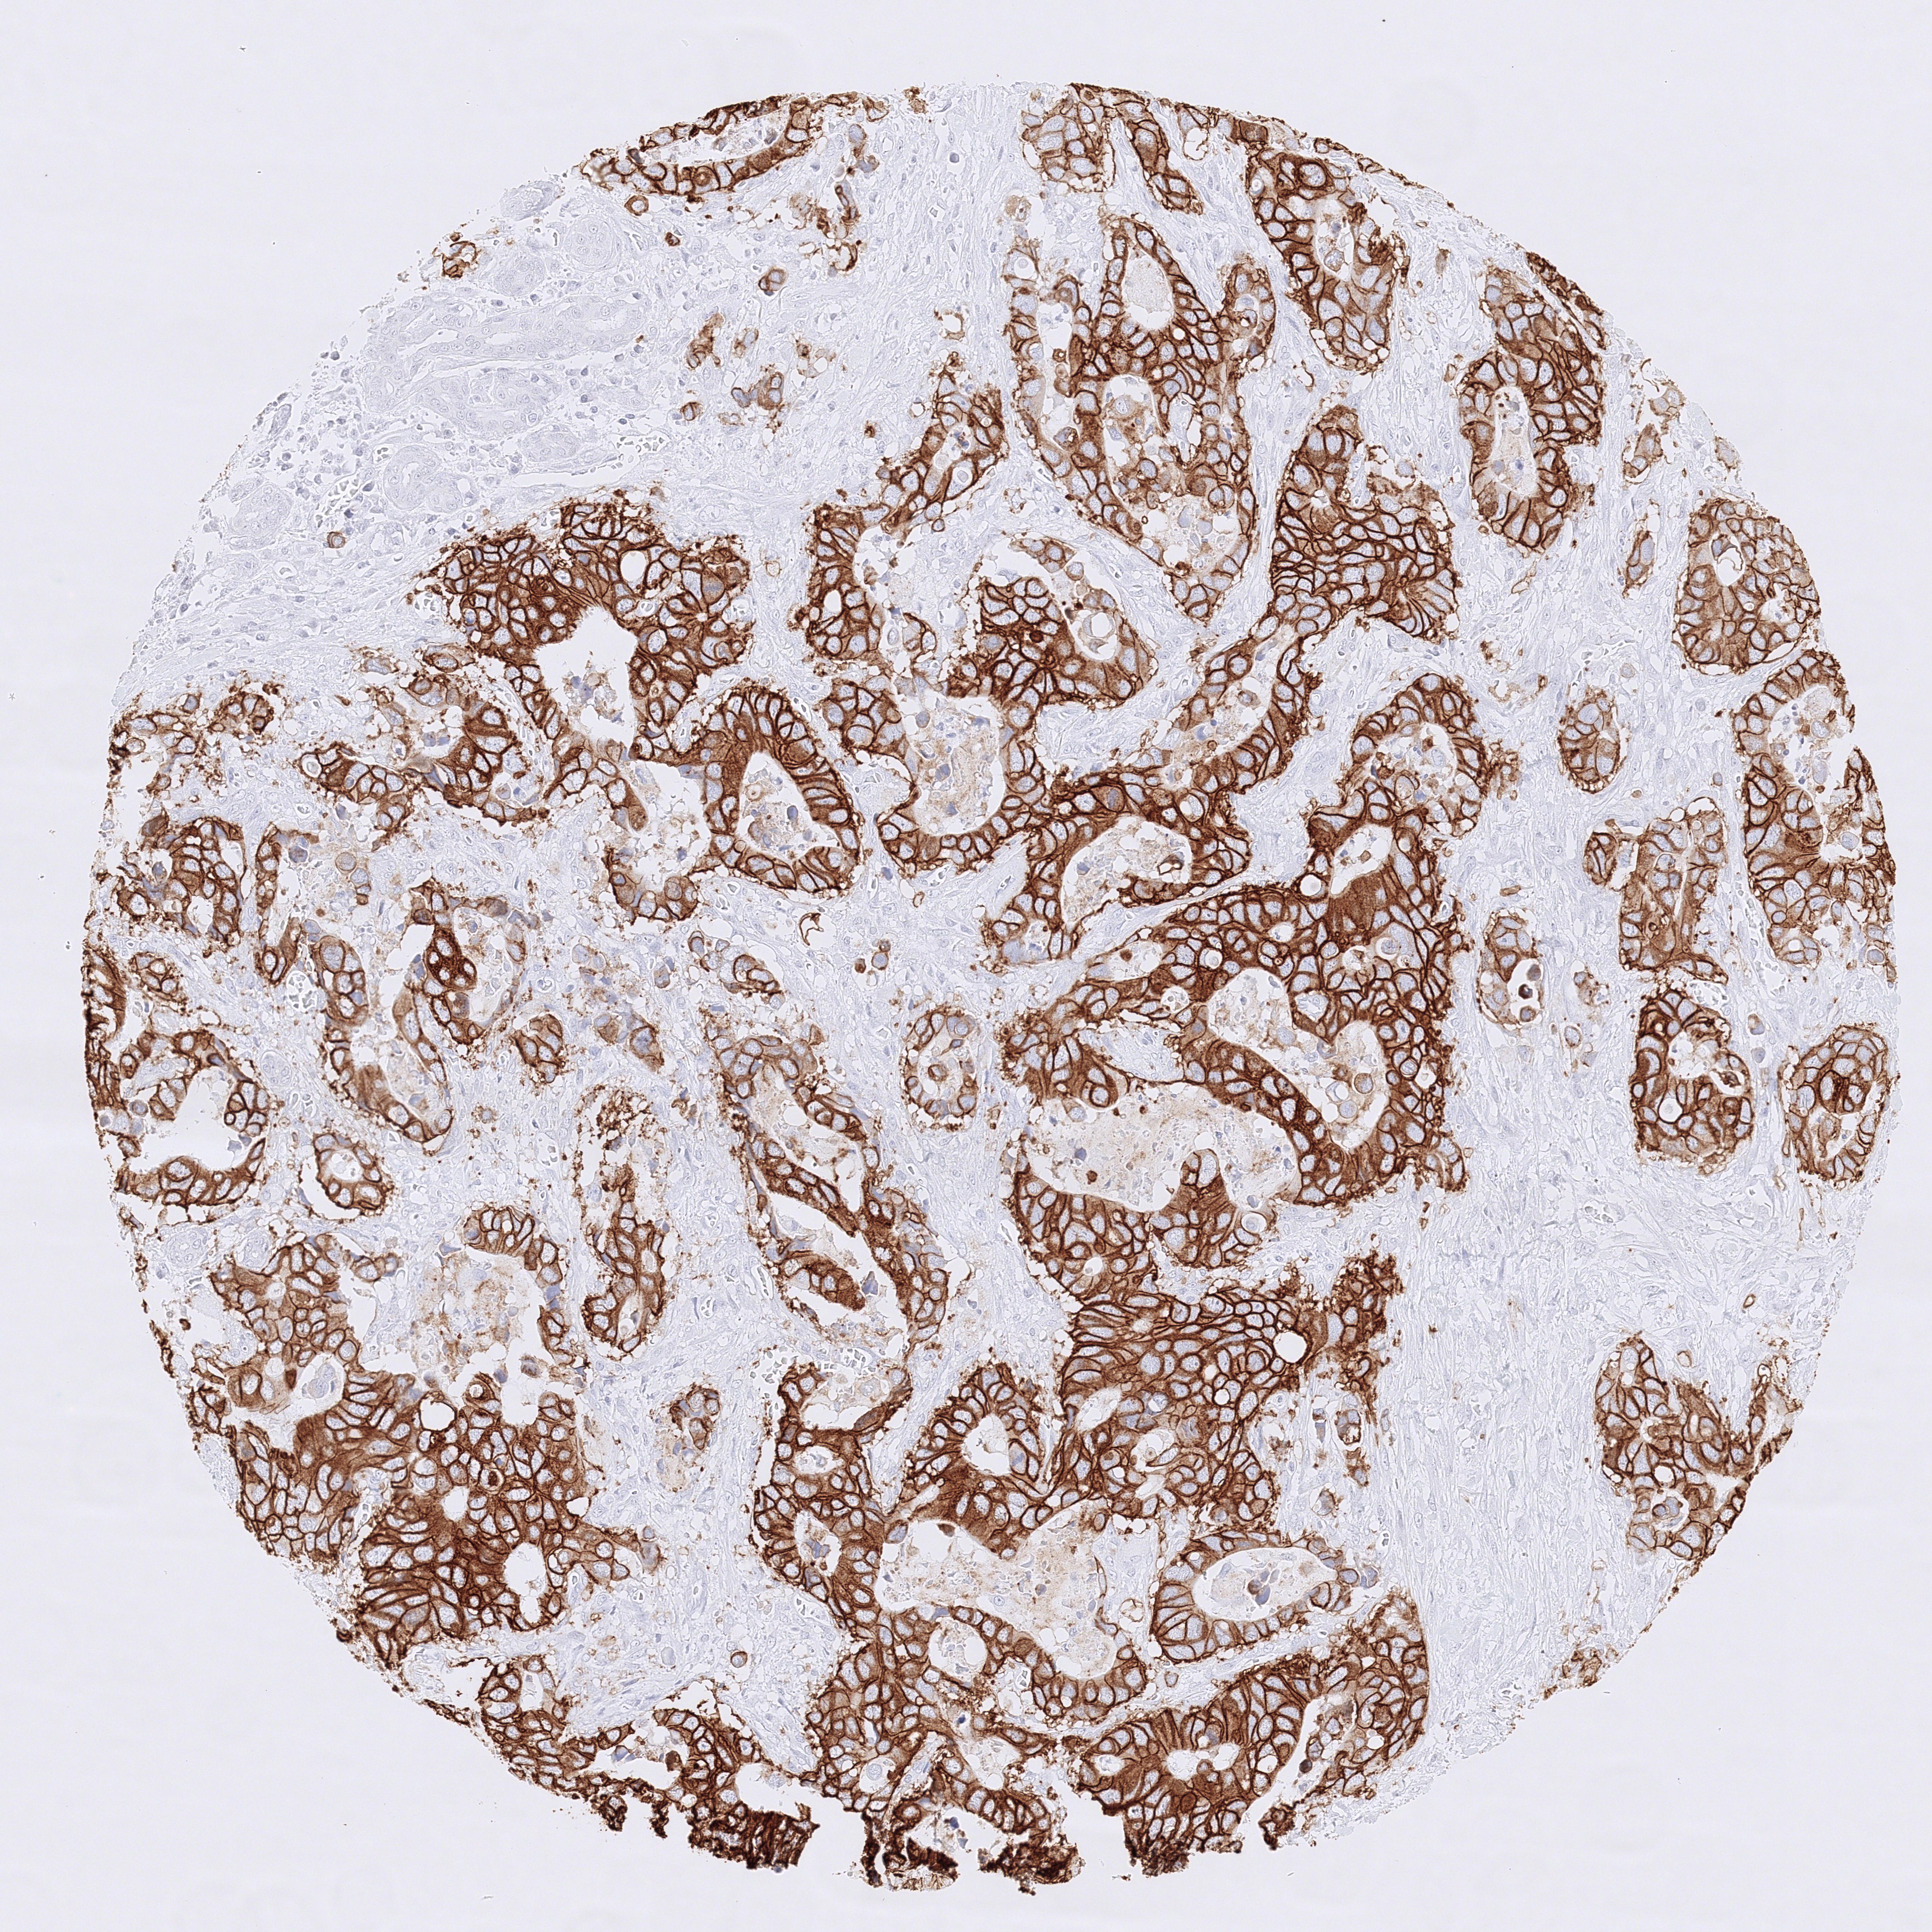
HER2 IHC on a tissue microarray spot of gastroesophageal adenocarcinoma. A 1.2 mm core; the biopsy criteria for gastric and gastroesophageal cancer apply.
IHC score: 3+
Interpretation: positive